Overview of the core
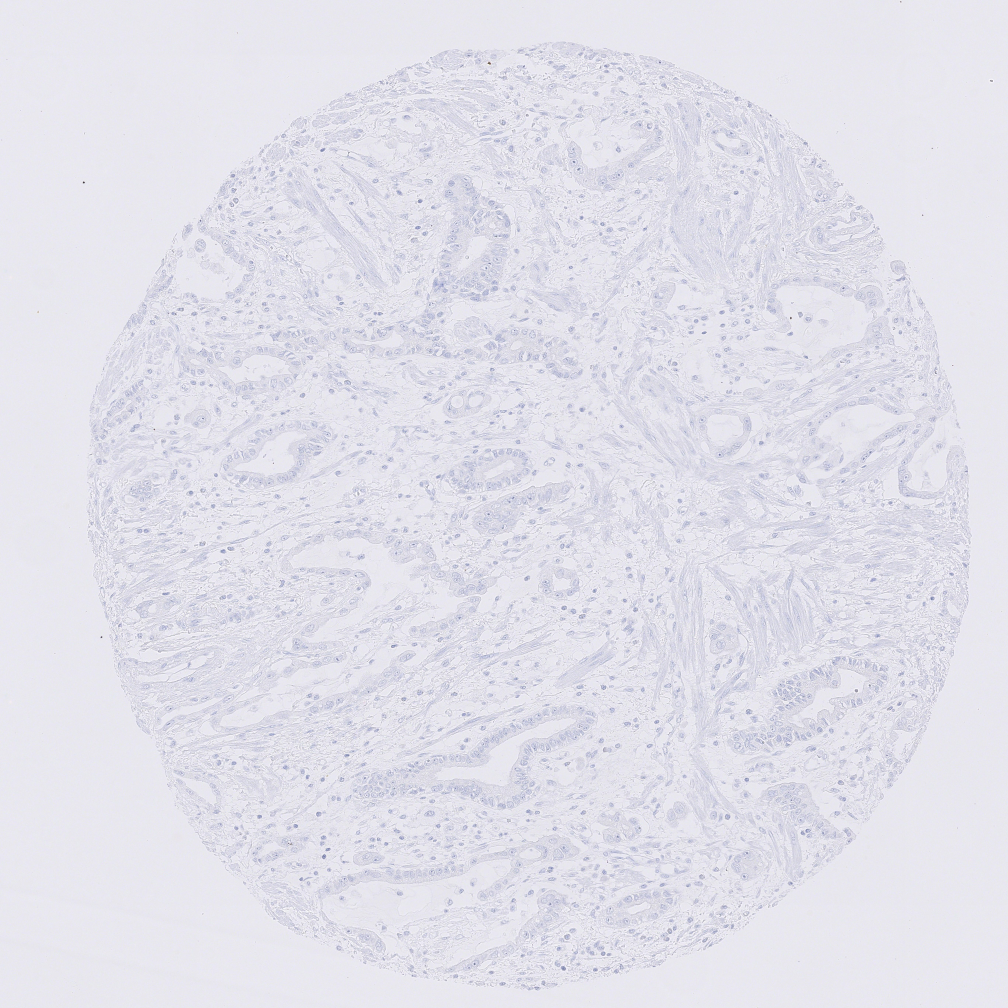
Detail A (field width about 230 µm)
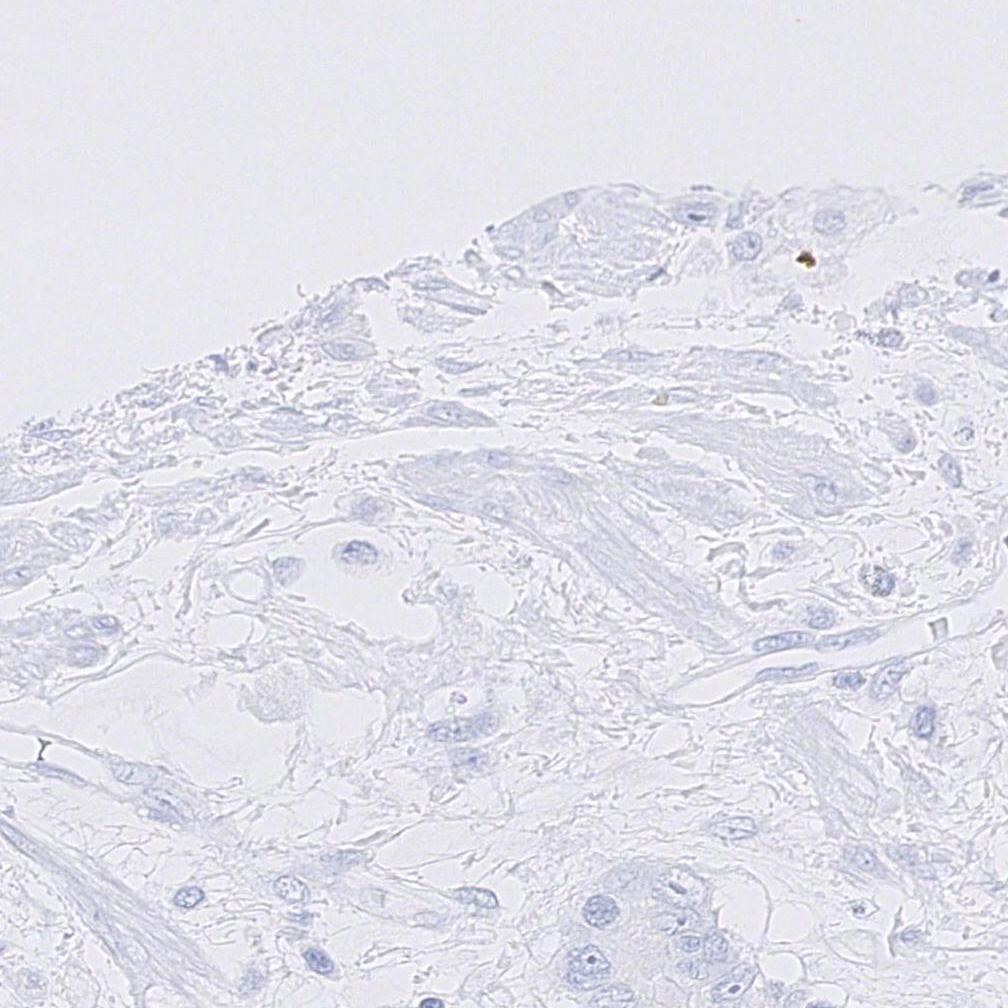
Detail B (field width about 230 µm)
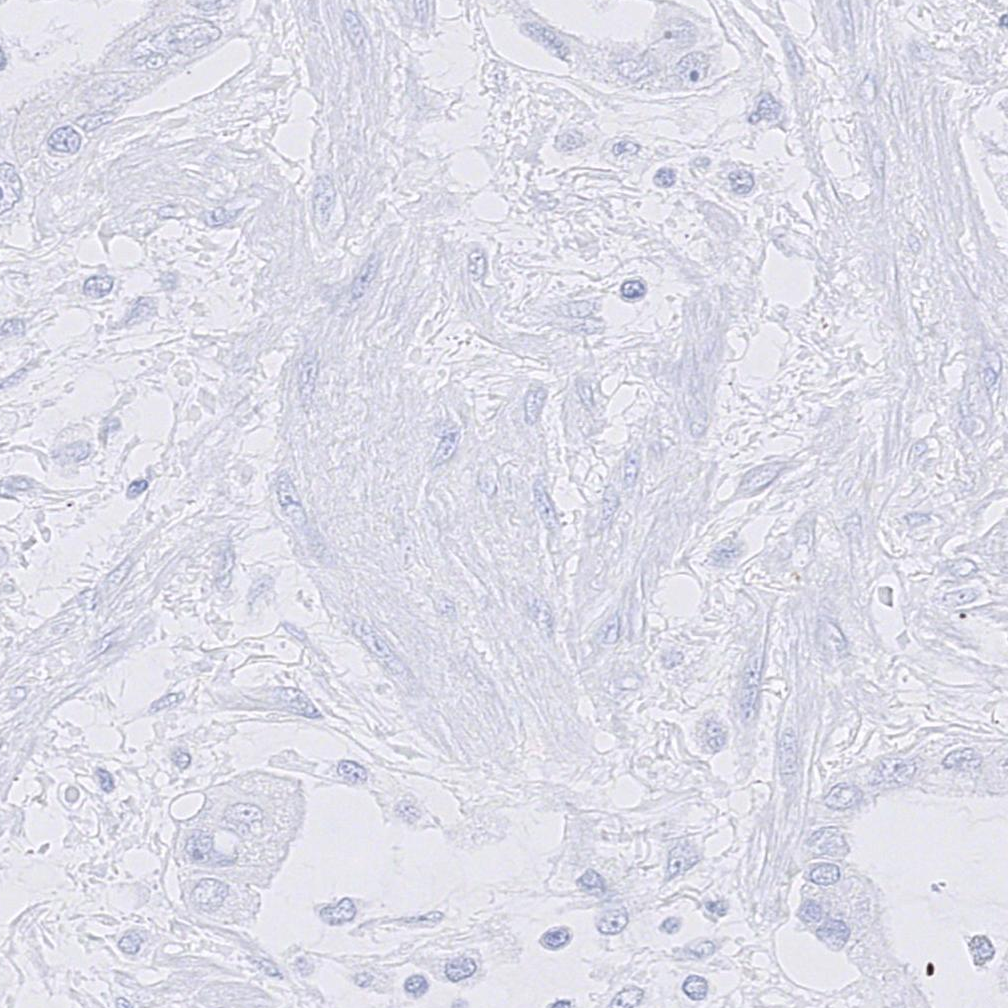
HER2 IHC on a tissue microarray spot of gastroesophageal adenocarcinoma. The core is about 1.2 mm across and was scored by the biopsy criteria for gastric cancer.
HER2 IHC score 0, defined as no membrane staining, or staining in fewer than 5 tumor cells. The result is negative.